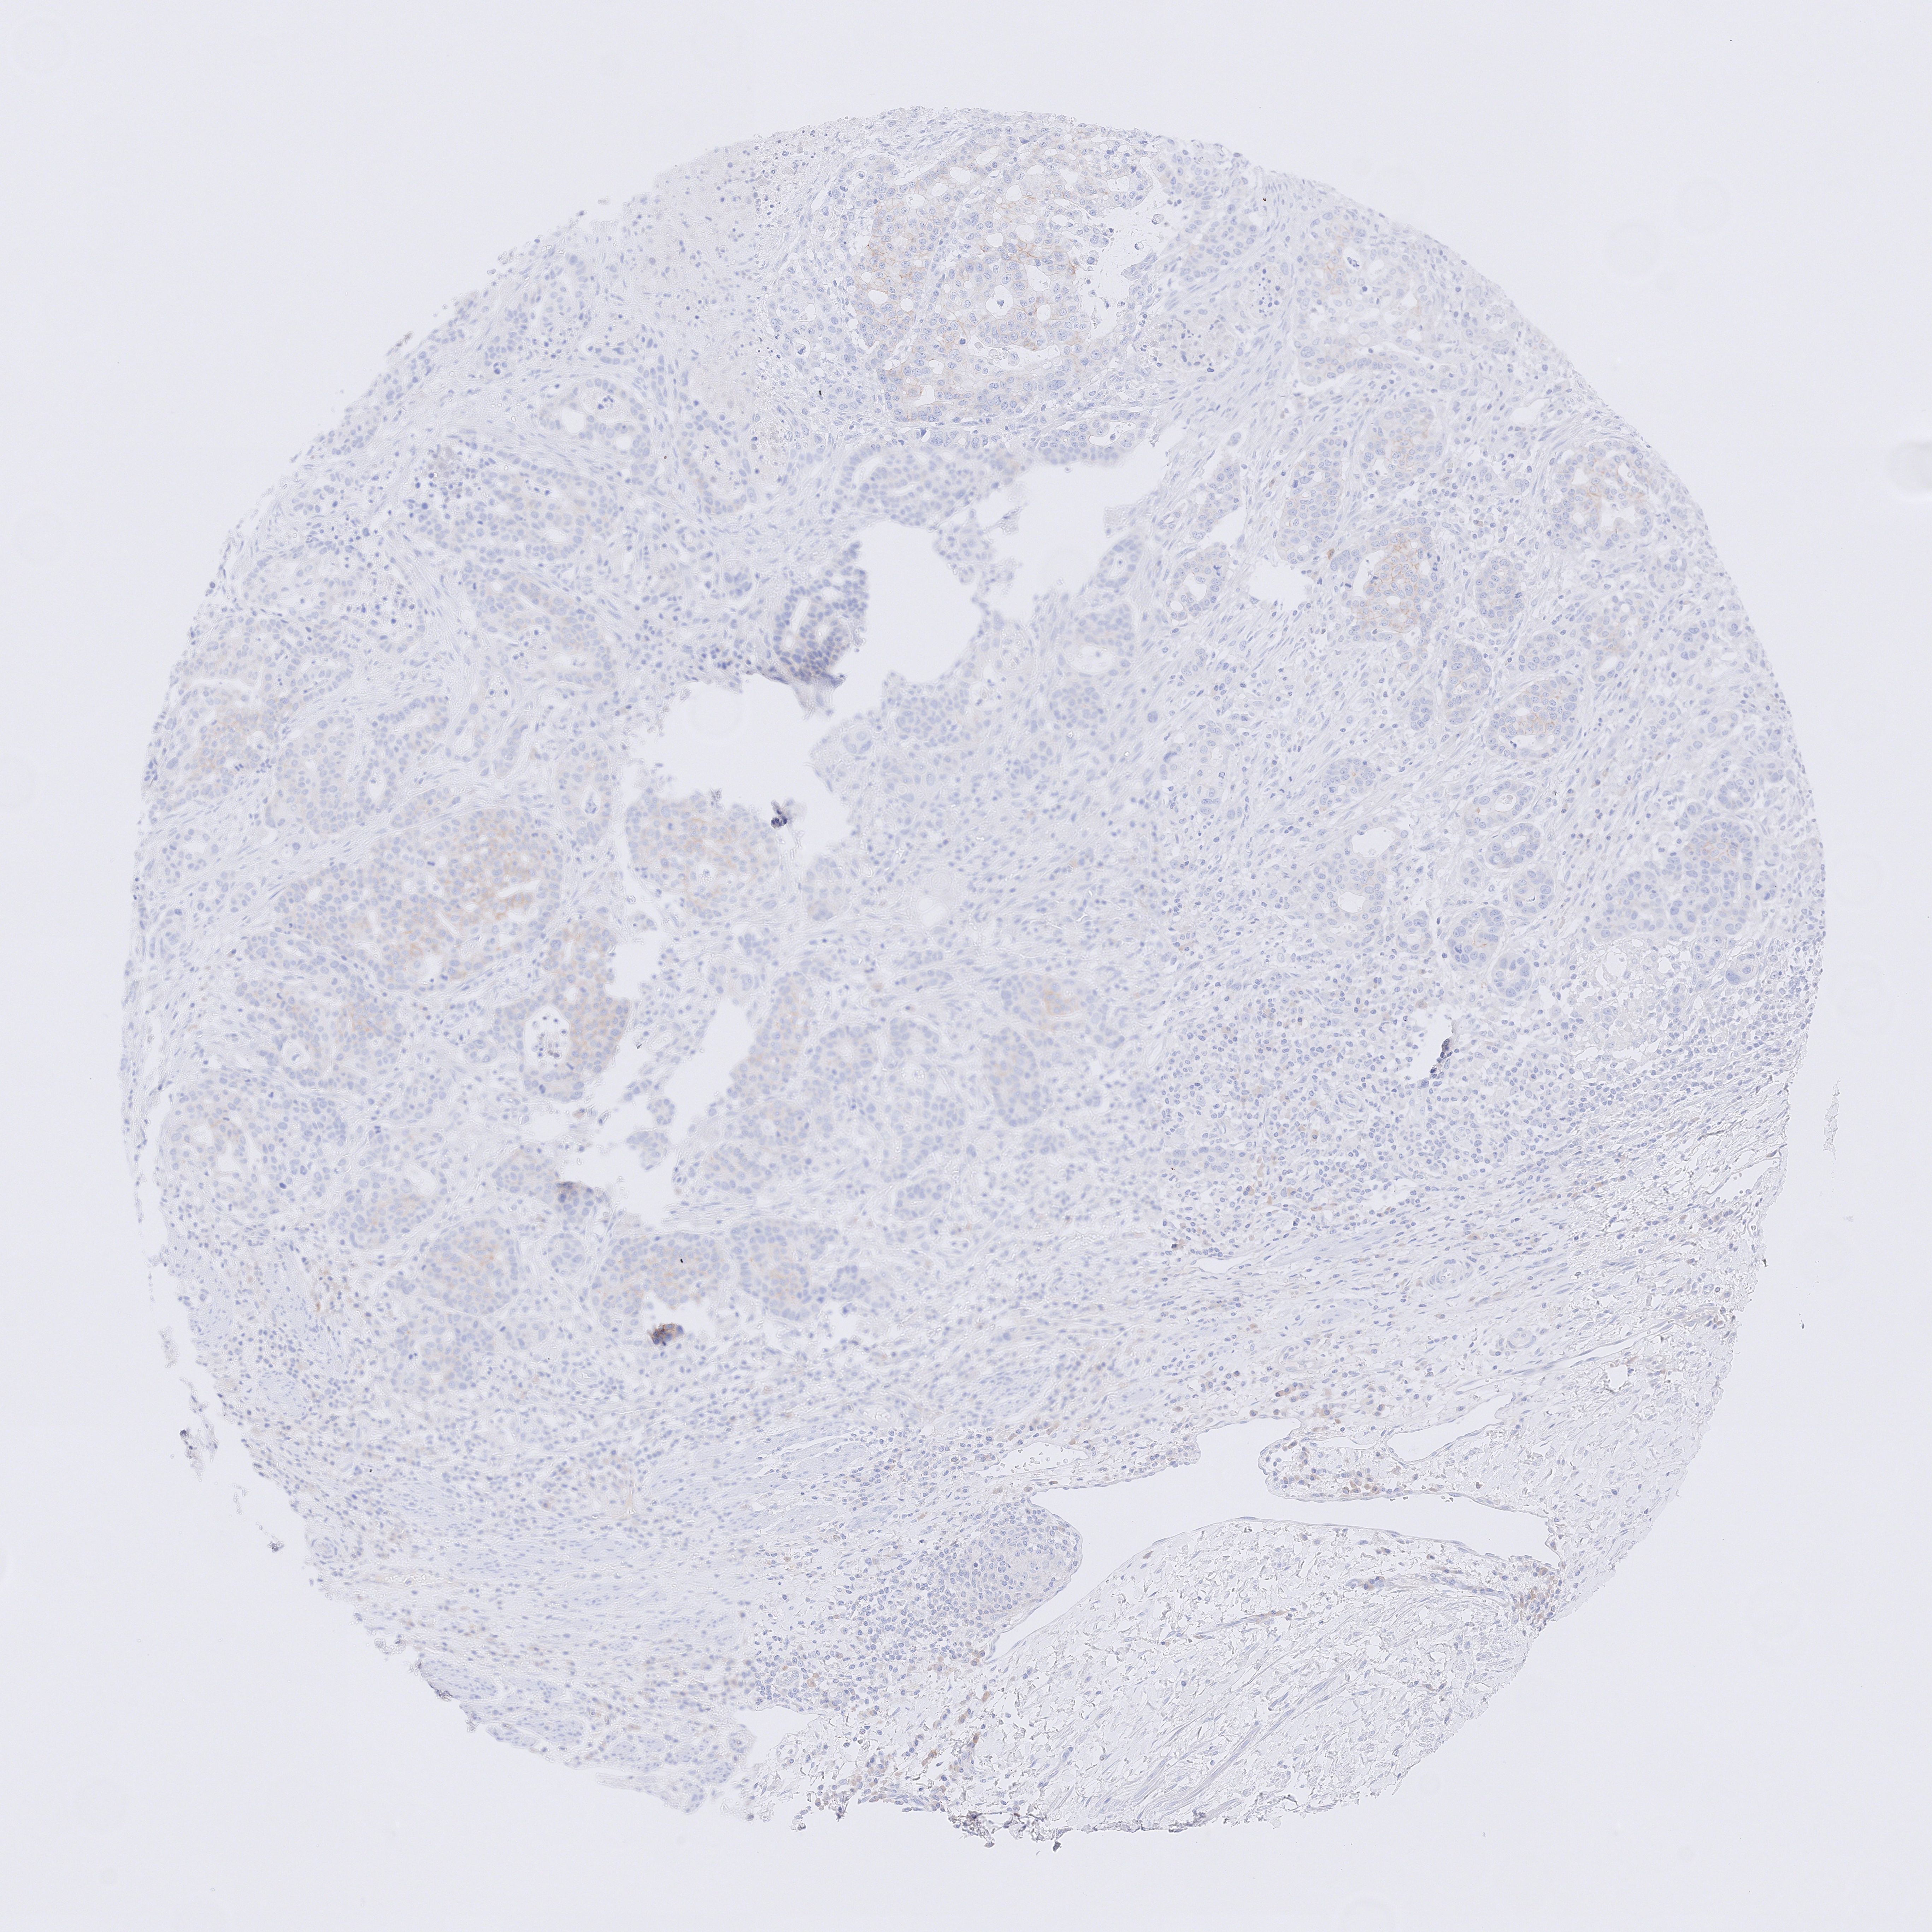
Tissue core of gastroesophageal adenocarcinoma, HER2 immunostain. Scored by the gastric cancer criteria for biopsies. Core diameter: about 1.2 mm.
{"her2_status": "negative"}